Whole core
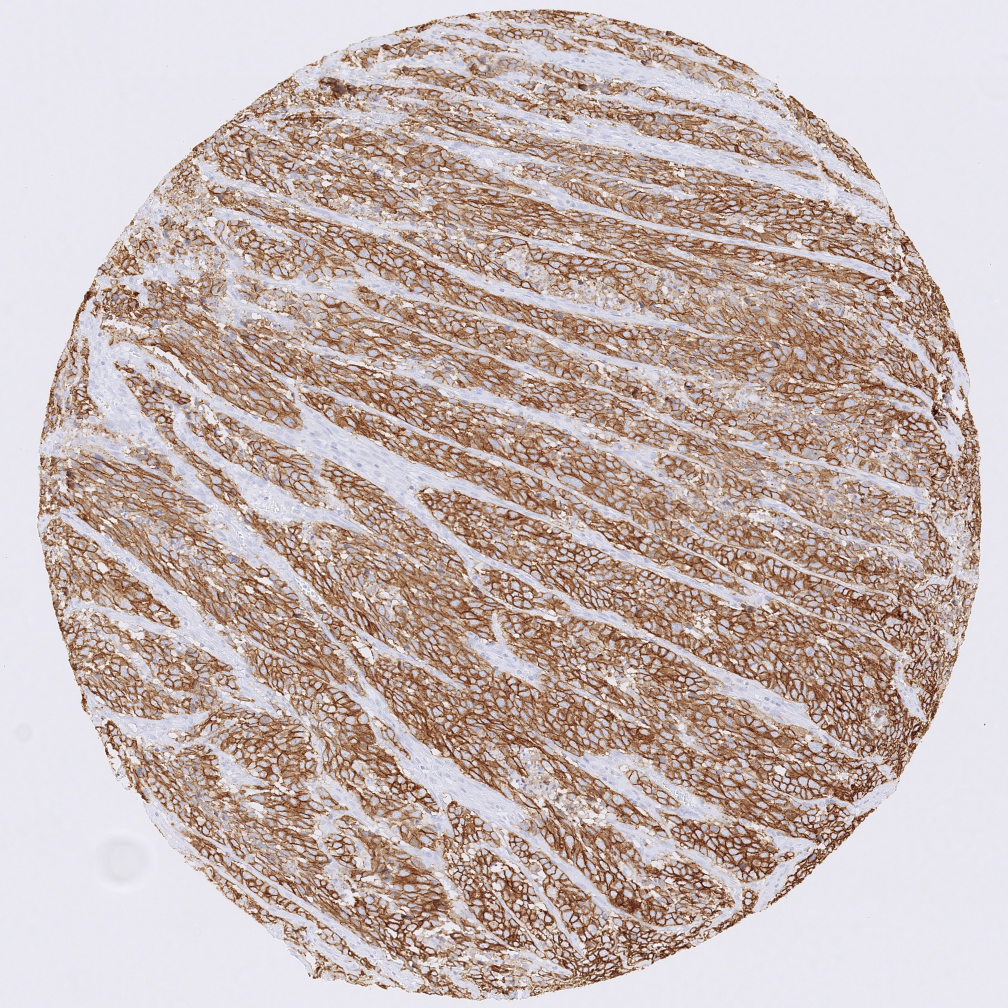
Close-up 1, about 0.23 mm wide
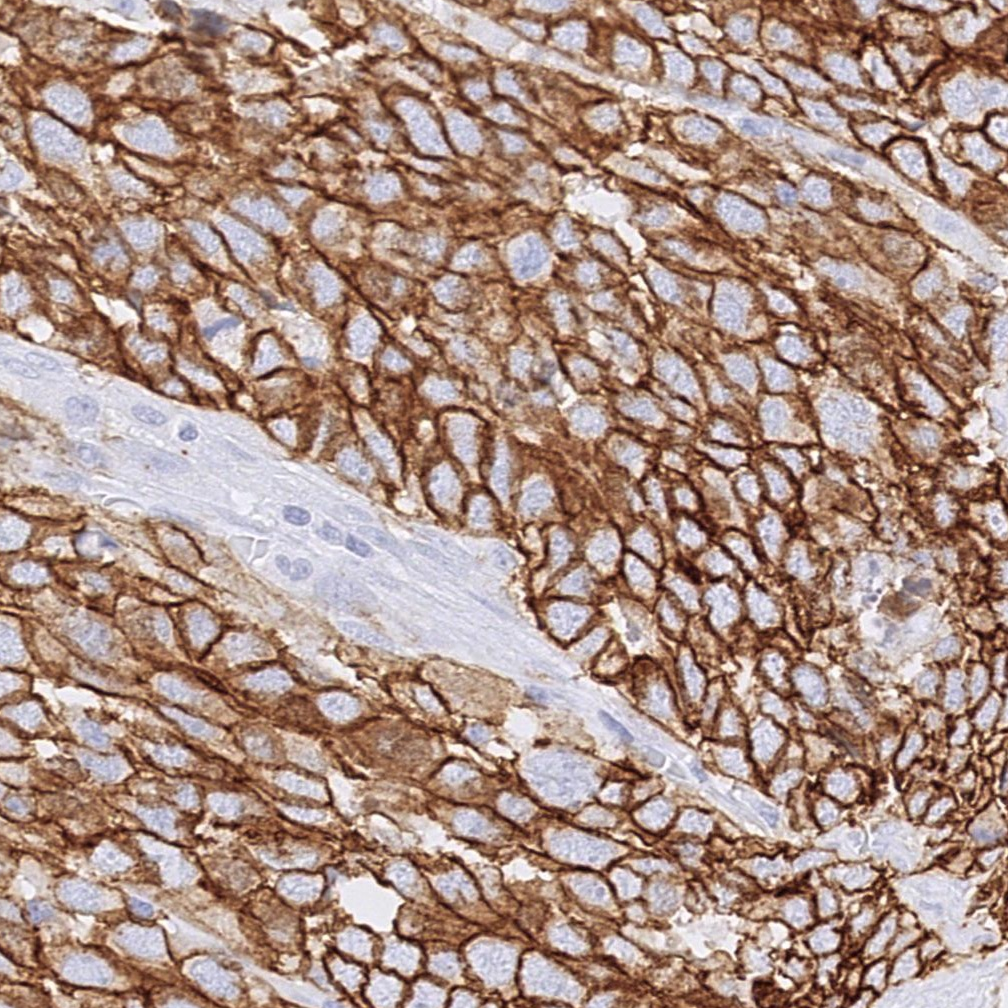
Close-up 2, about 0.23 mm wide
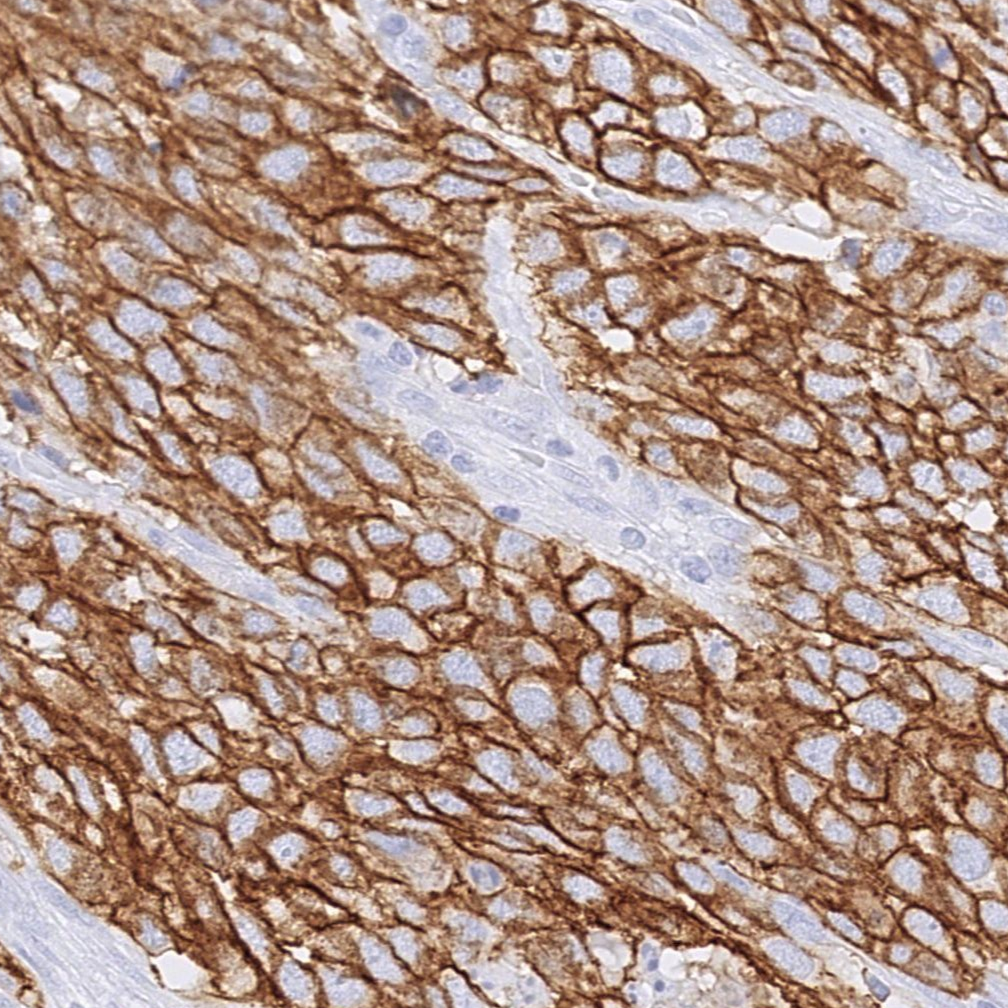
HER2 immunohistochemistry of a gastroesophageal adenocarcinoma, tissue microarray core.
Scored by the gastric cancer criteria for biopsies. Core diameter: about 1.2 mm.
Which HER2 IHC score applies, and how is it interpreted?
Score 3+, which is positive.